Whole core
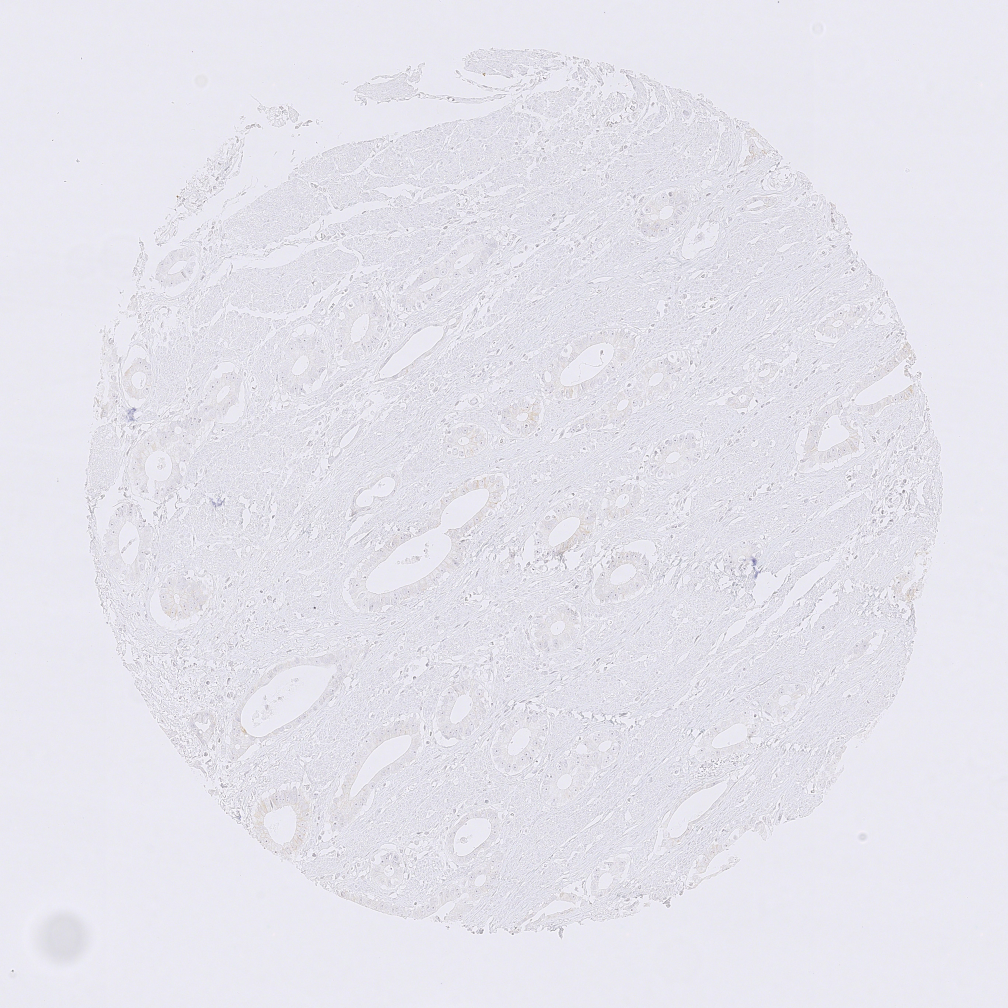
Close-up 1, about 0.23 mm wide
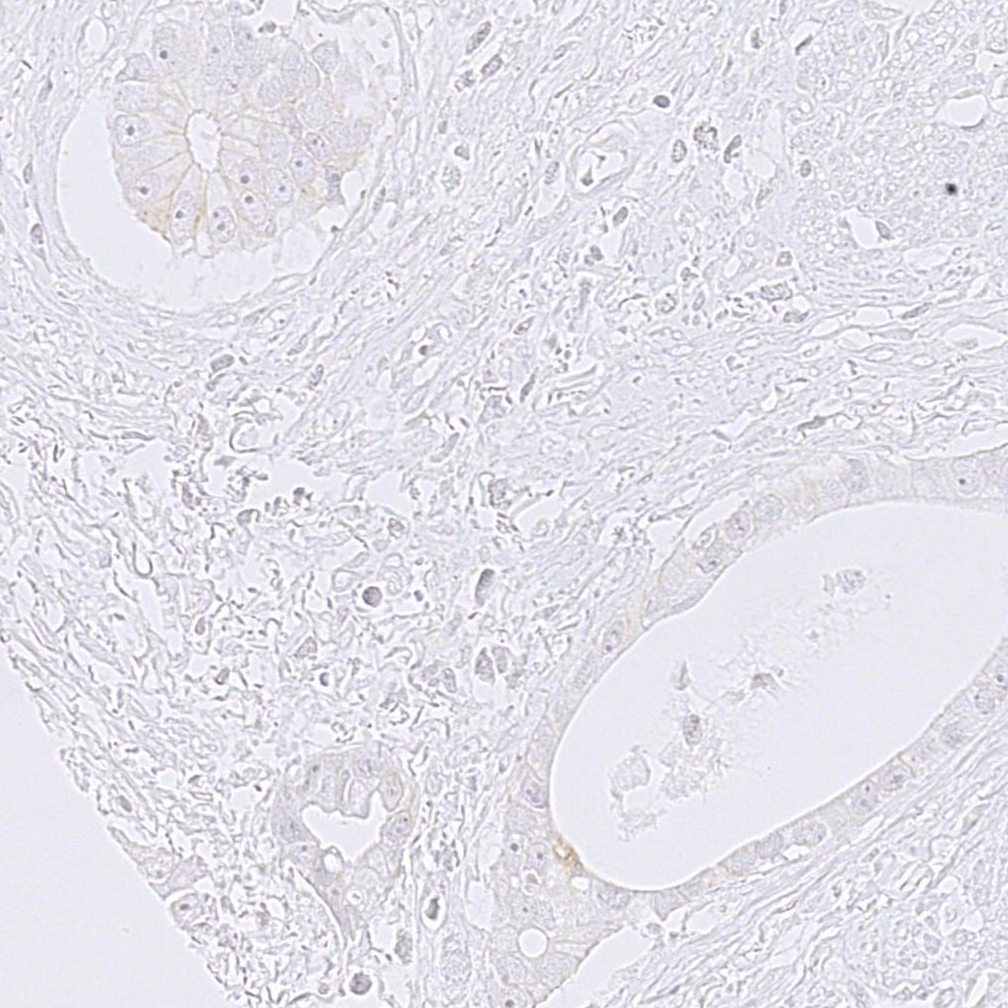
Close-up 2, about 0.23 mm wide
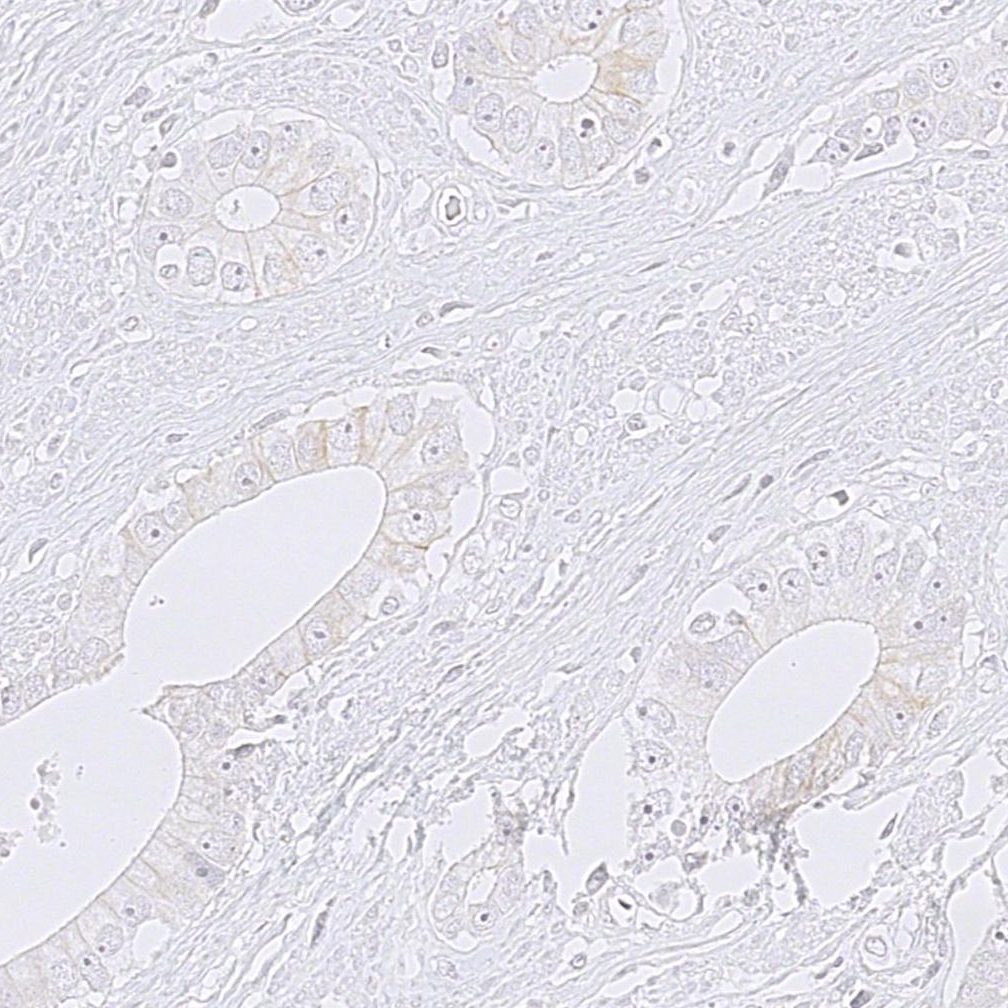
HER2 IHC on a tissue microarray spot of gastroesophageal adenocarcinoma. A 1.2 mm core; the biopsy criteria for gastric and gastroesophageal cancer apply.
HER2 score 0, negative.